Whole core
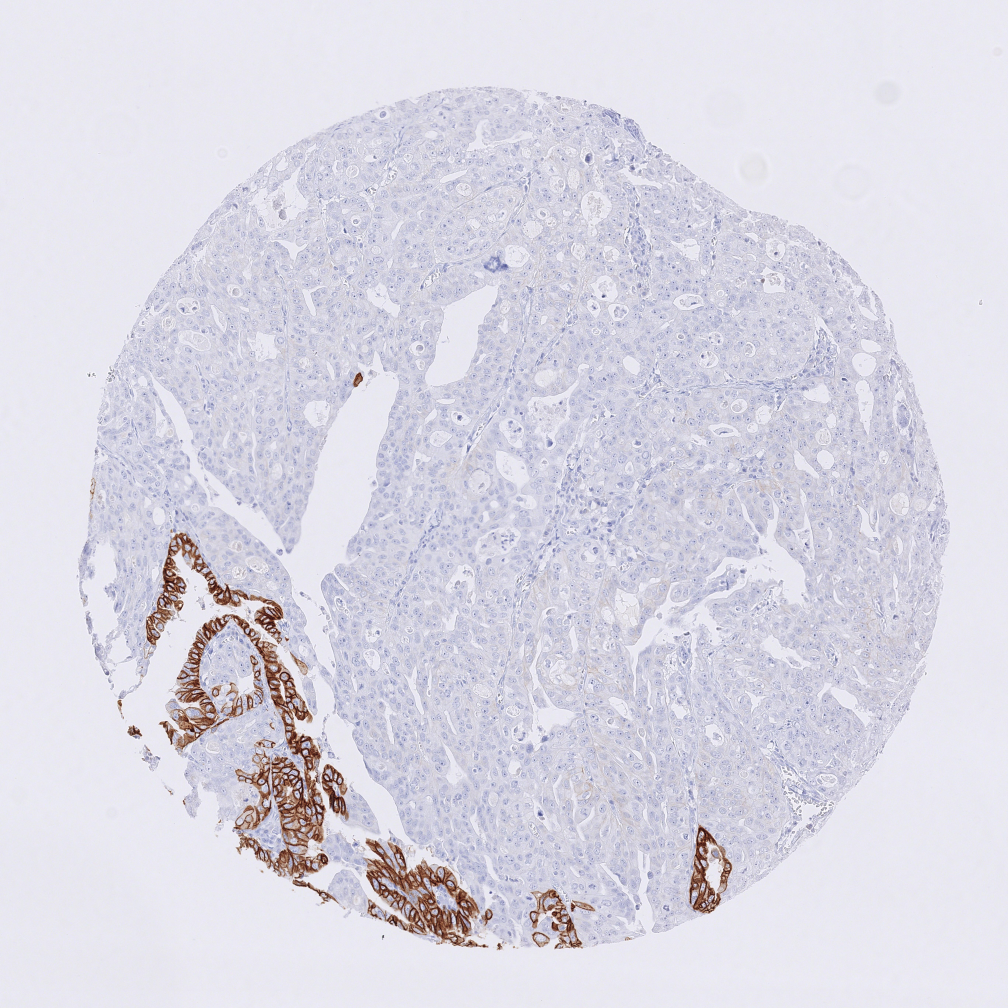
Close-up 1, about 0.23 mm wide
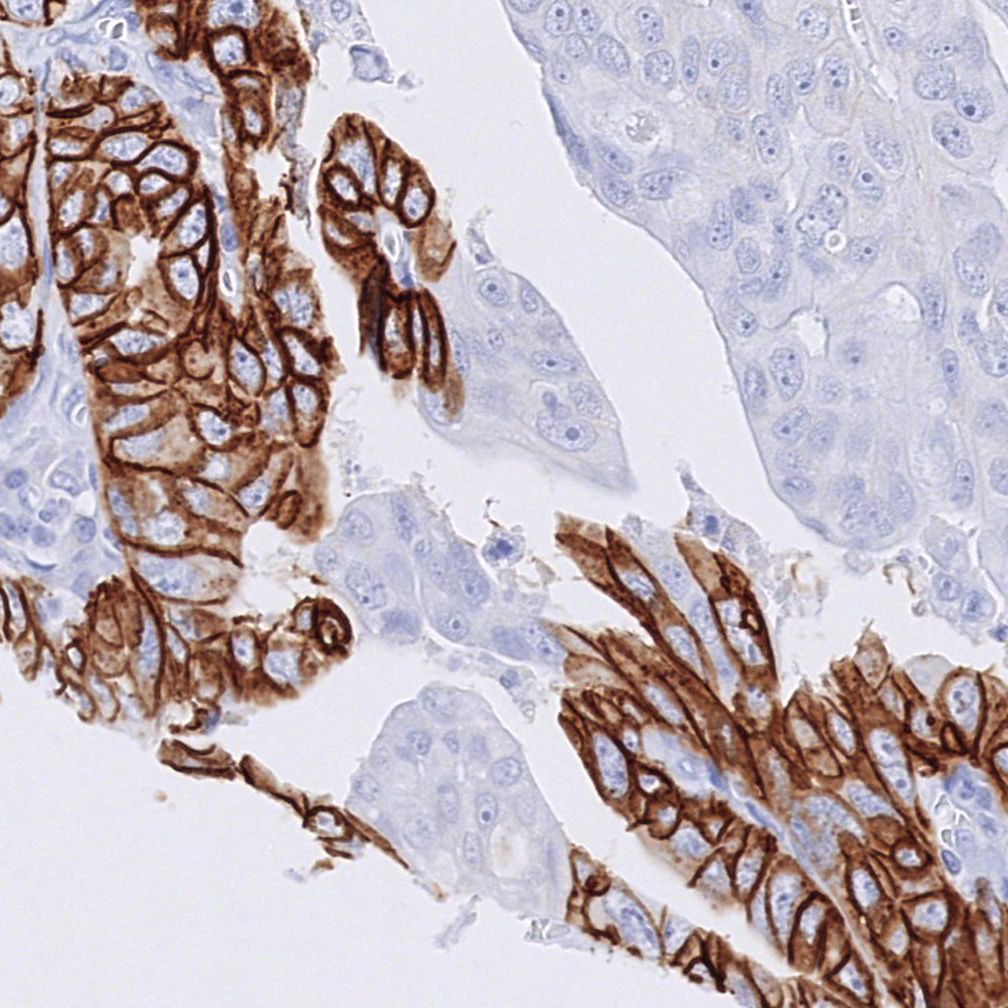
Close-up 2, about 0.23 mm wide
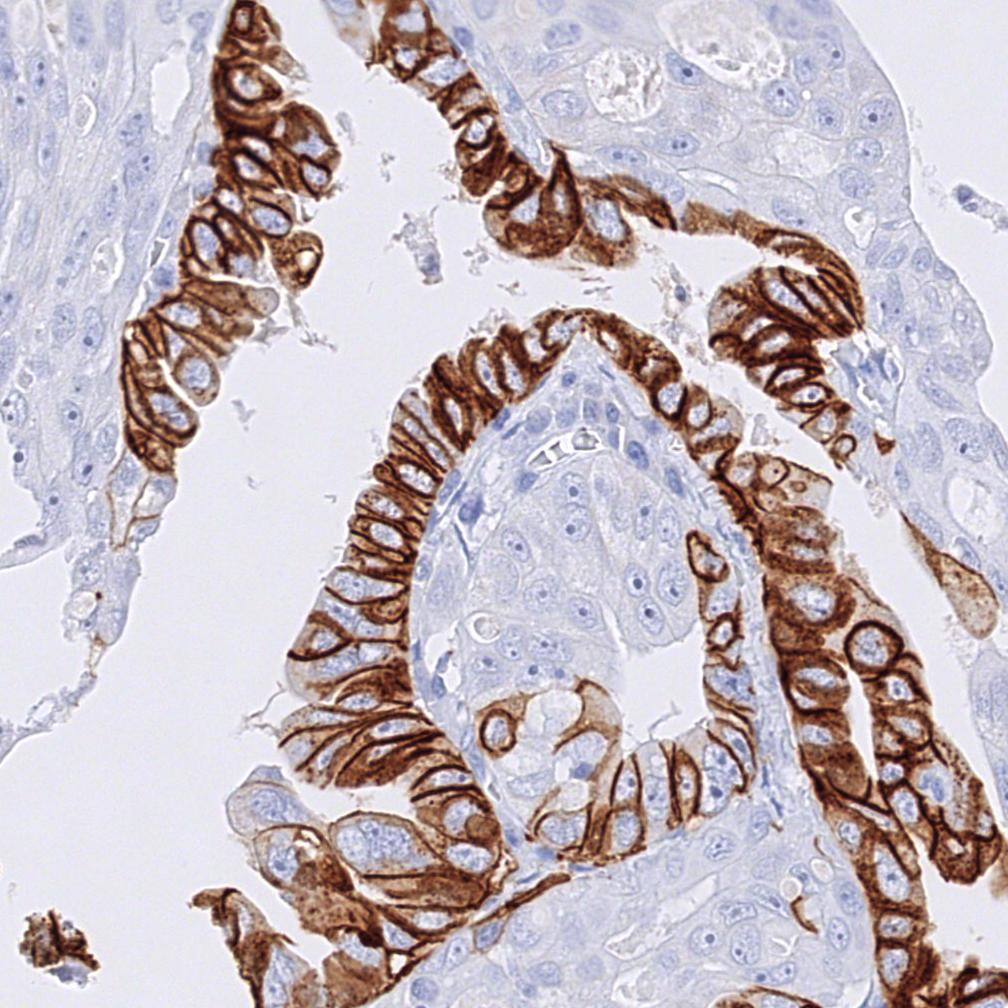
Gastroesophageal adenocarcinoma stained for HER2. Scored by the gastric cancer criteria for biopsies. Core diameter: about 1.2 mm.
Positive for HER2 by immunohistochemistry (score 3+).